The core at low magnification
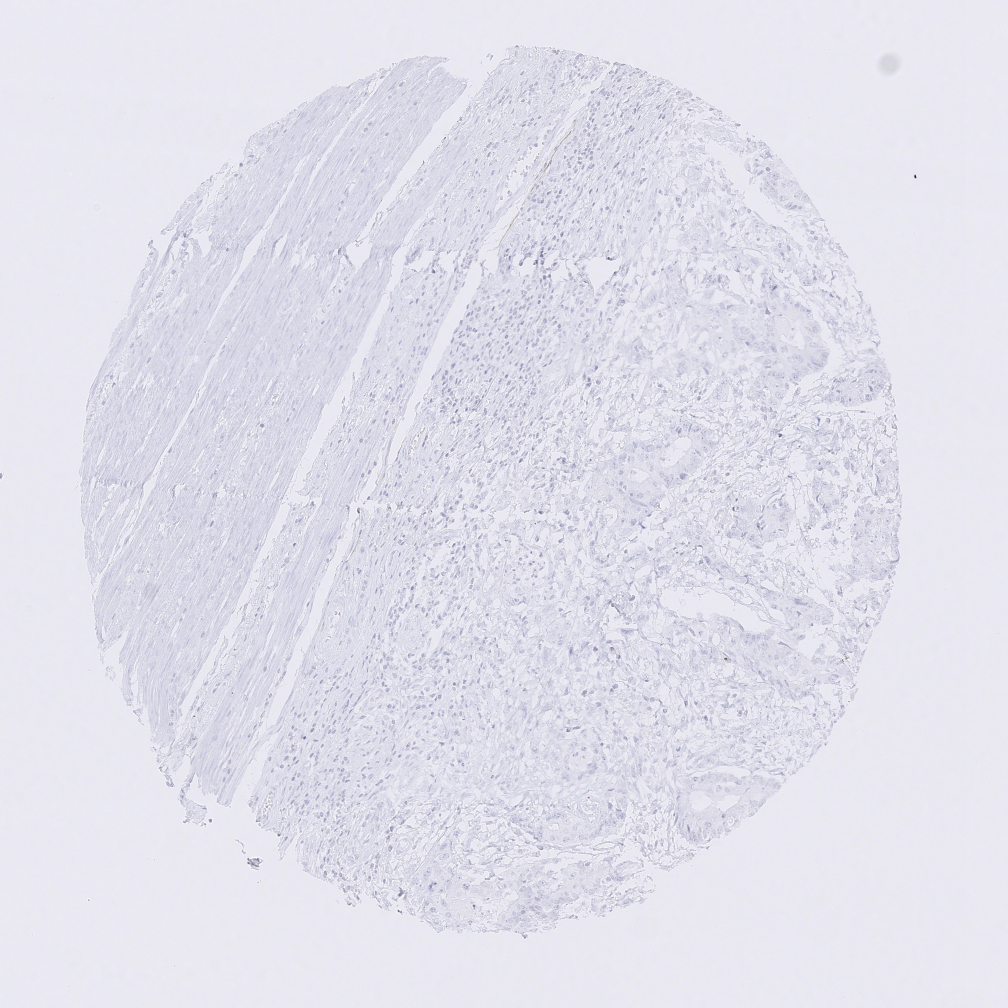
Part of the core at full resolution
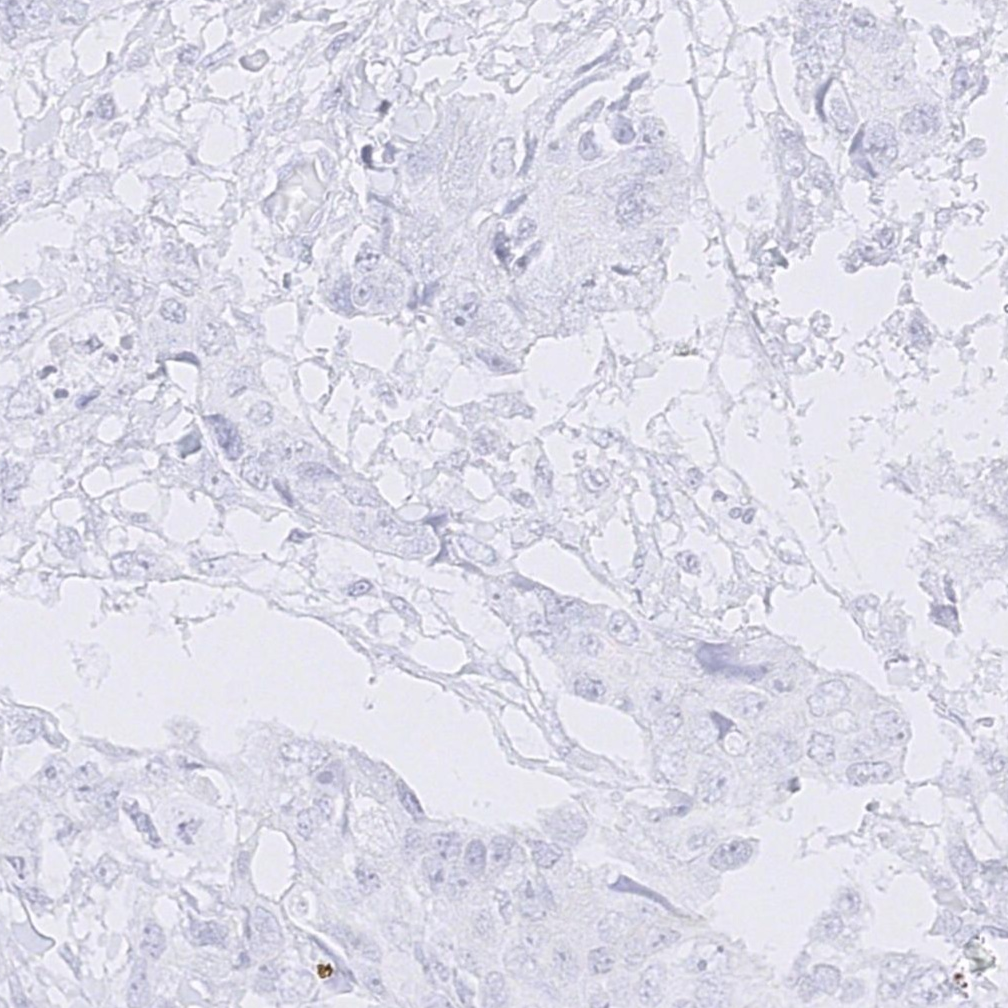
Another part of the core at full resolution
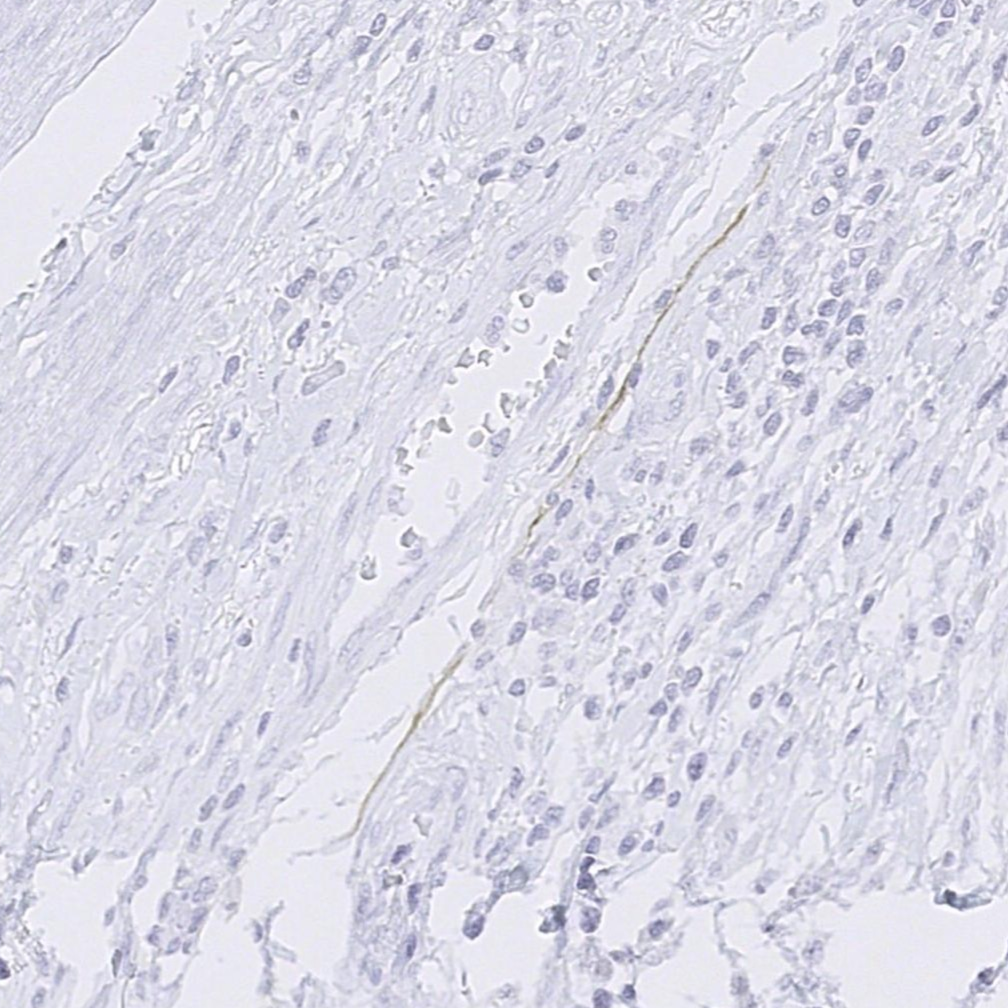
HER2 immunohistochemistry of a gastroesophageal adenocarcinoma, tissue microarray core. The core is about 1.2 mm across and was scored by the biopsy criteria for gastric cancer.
HER2 score: 0
Interpretation: negative